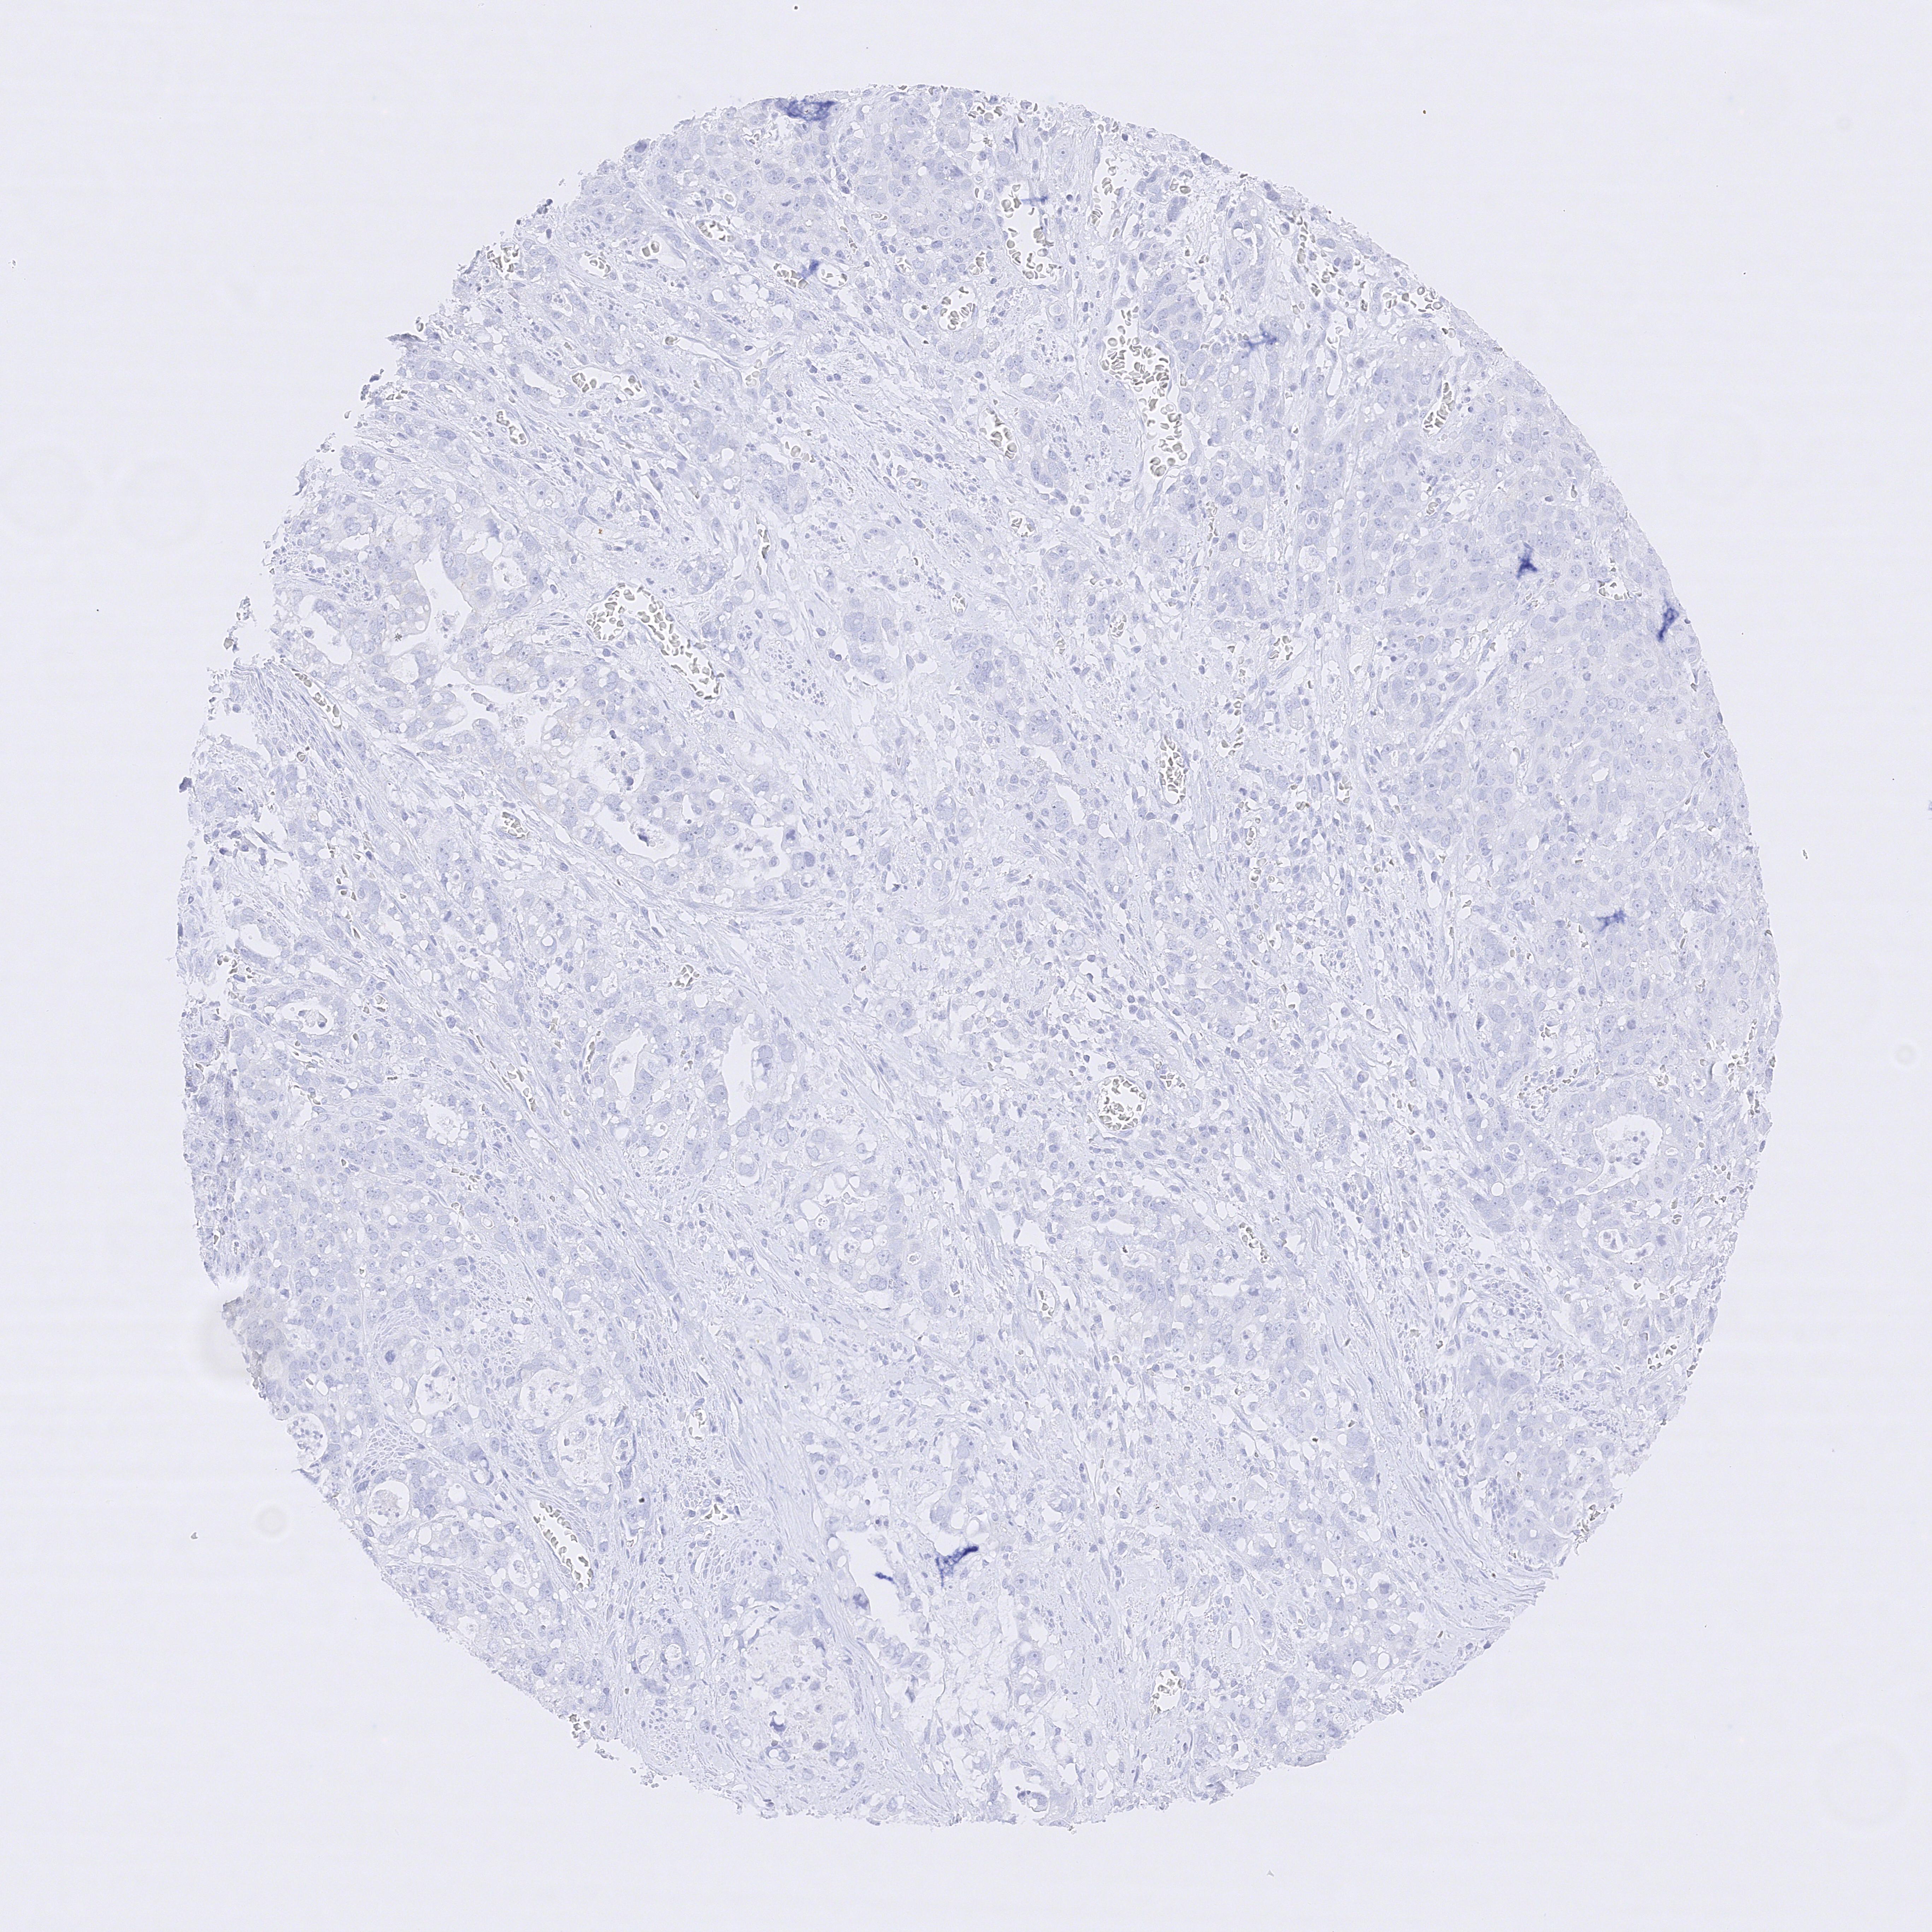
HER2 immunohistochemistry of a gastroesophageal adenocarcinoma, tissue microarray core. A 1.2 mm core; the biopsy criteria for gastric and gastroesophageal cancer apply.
HER2 IHC score: 0
Interpretation: negative